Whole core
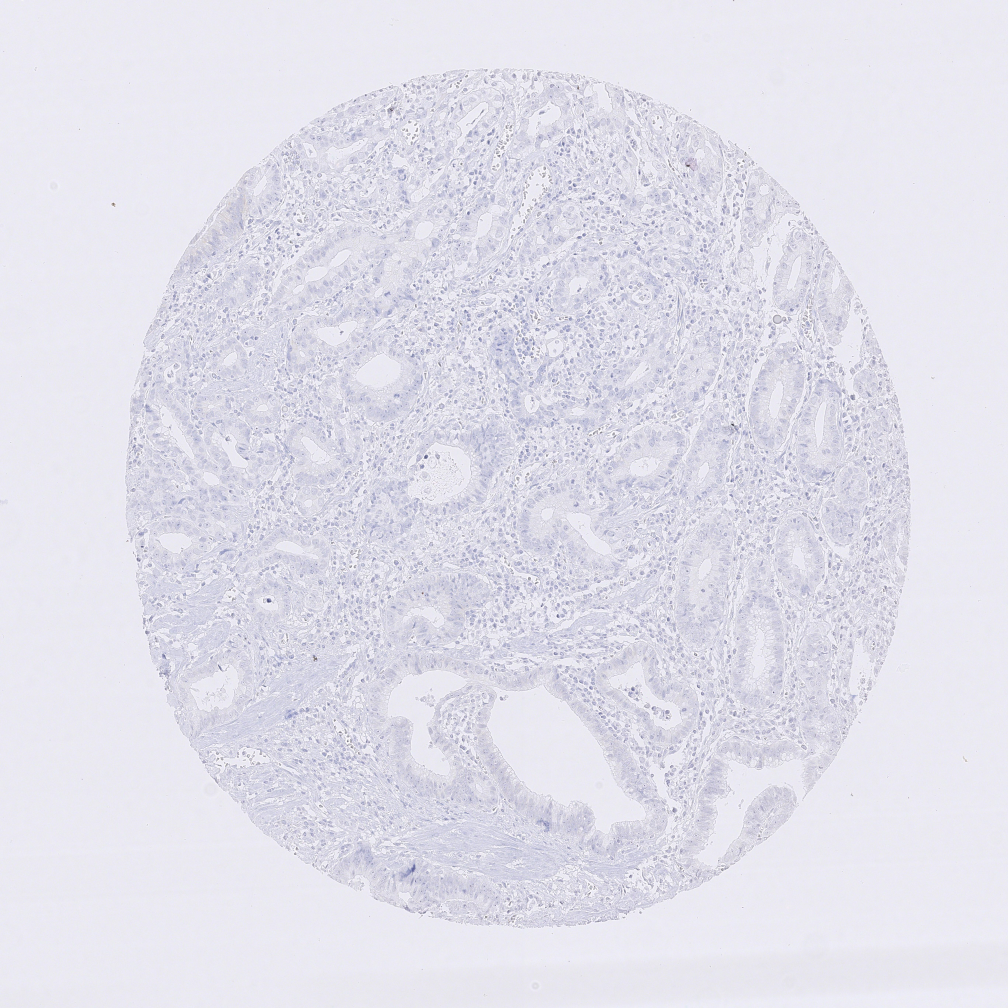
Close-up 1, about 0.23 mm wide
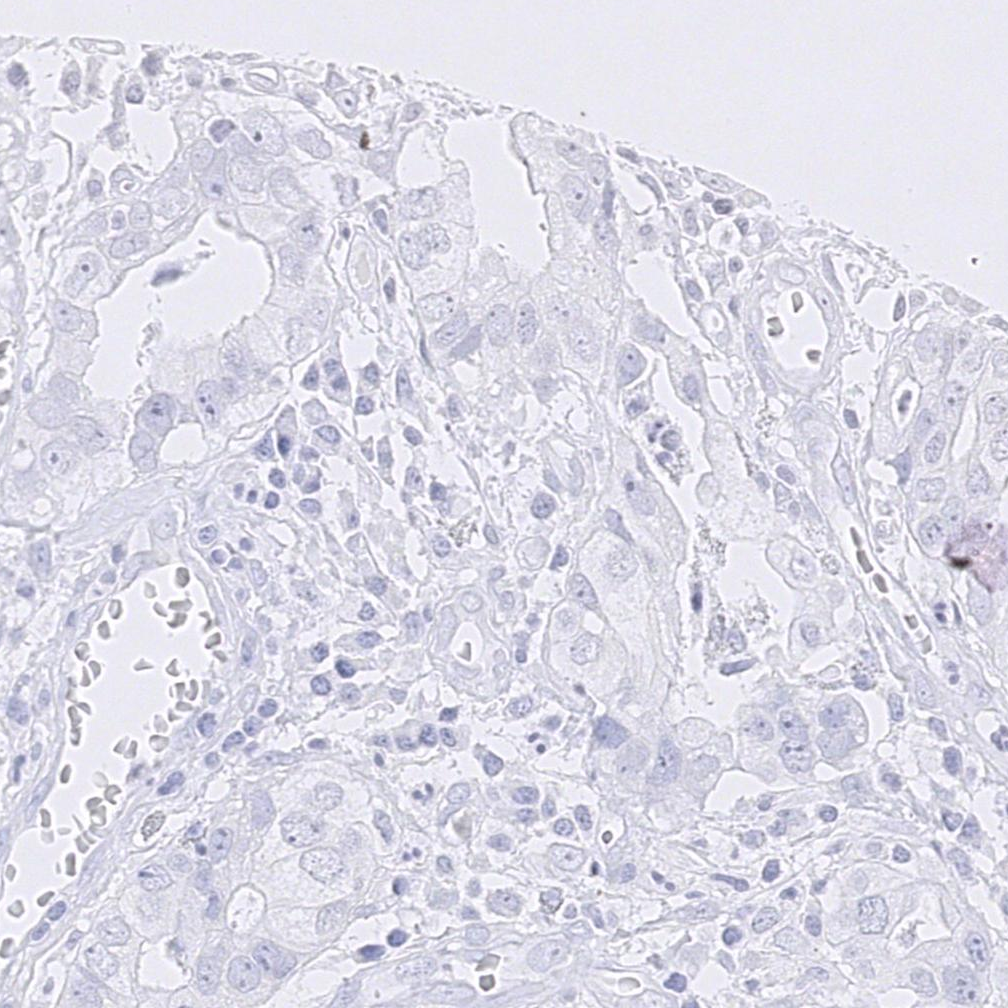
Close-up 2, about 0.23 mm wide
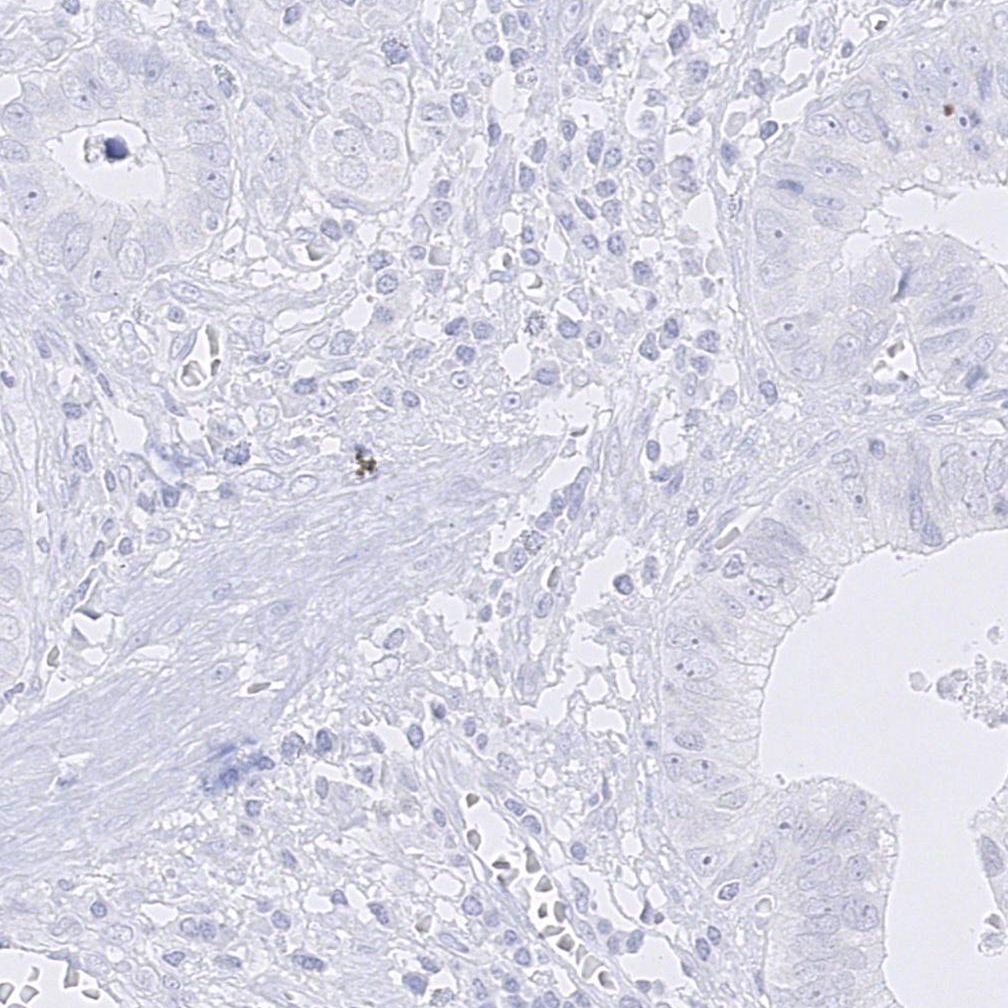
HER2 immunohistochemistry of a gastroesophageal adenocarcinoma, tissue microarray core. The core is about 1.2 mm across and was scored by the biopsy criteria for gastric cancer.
IHC score: 0, negative. This score means no membrane staining, or staining in fewer than 5 tumor cells.